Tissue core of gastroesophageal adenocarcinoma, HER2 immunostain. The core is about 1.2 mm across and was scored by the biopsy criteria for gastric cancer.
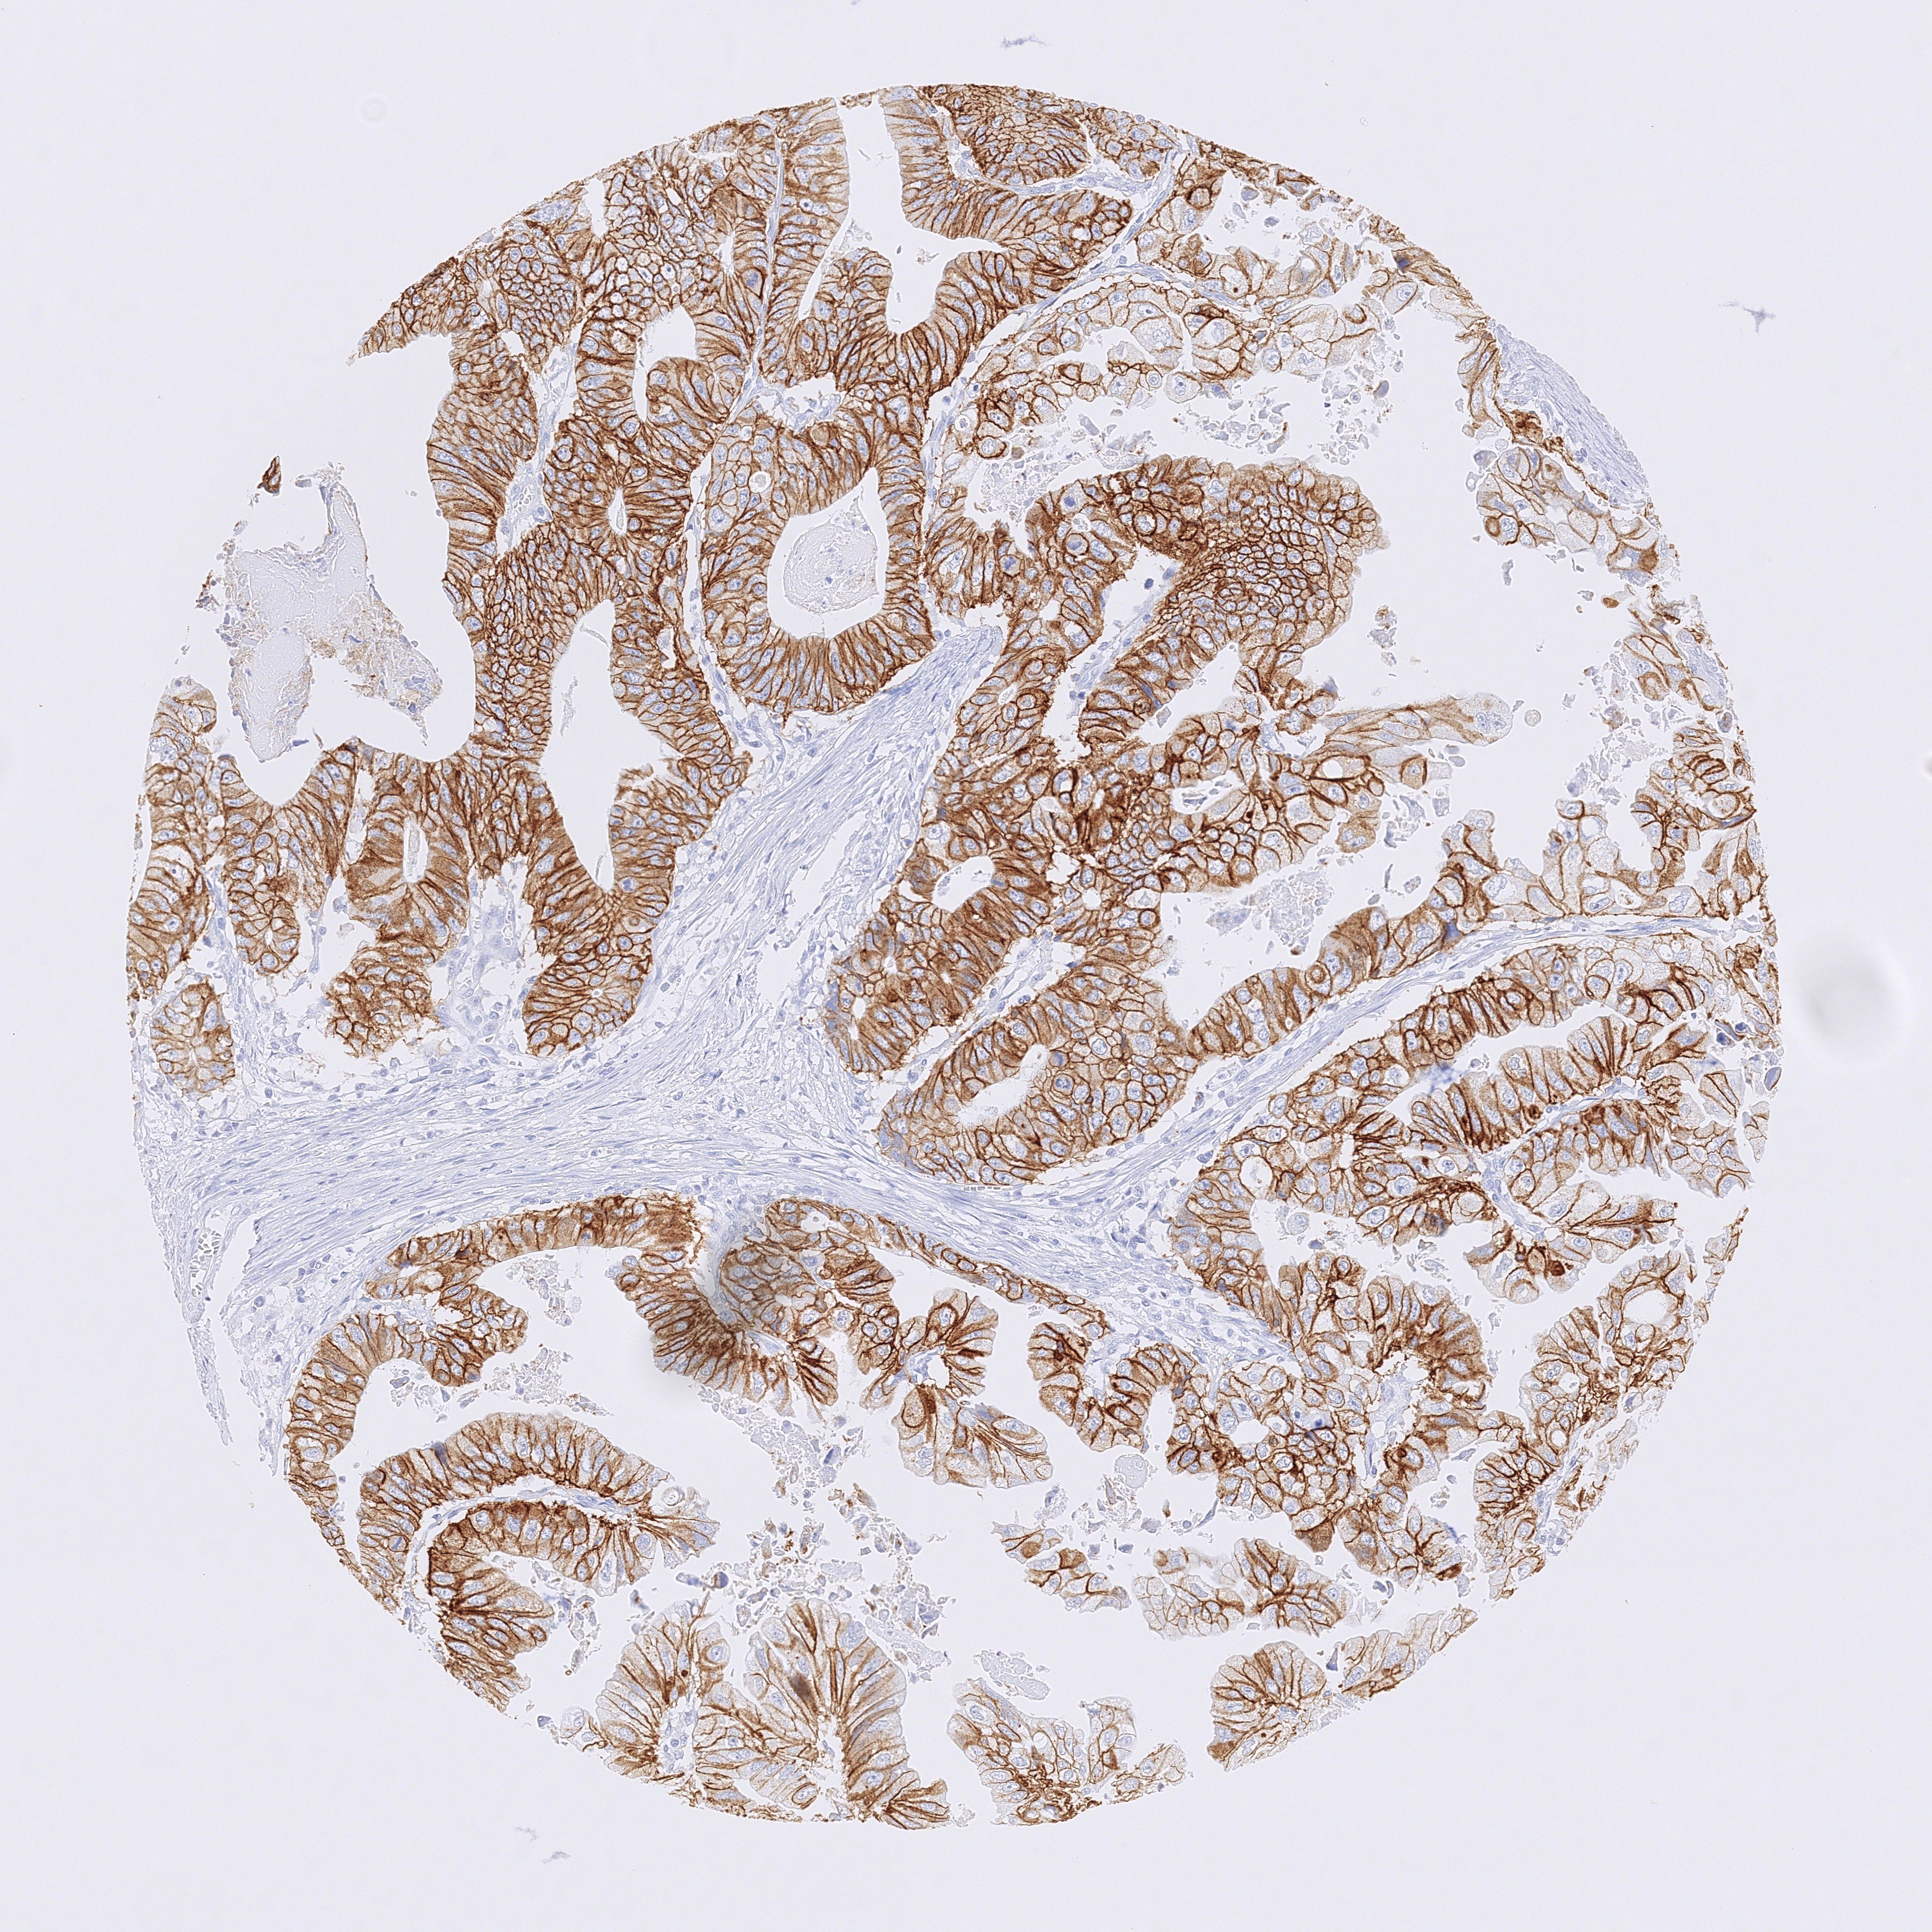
HER2 score 3+, defined as strong complete, basolateral or lateral membrane staining in a group of at least 5 tumor cells. The result is positive.